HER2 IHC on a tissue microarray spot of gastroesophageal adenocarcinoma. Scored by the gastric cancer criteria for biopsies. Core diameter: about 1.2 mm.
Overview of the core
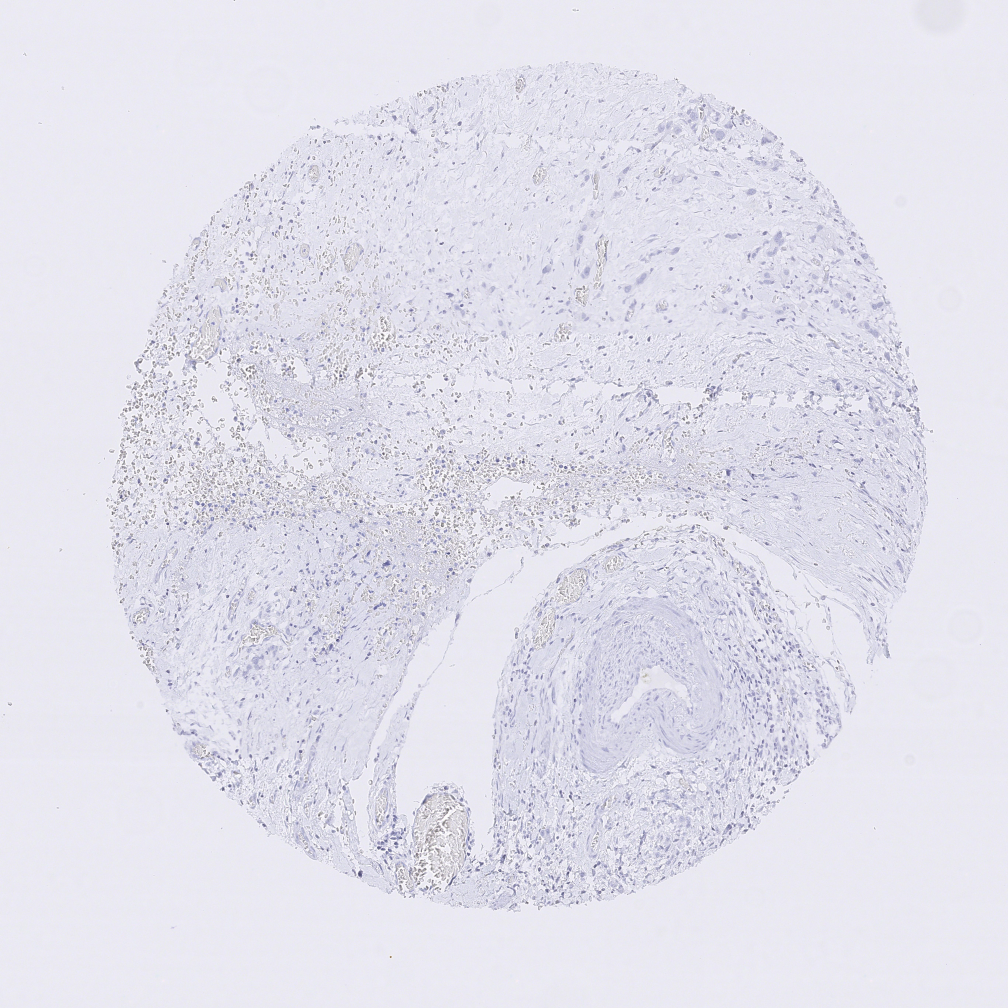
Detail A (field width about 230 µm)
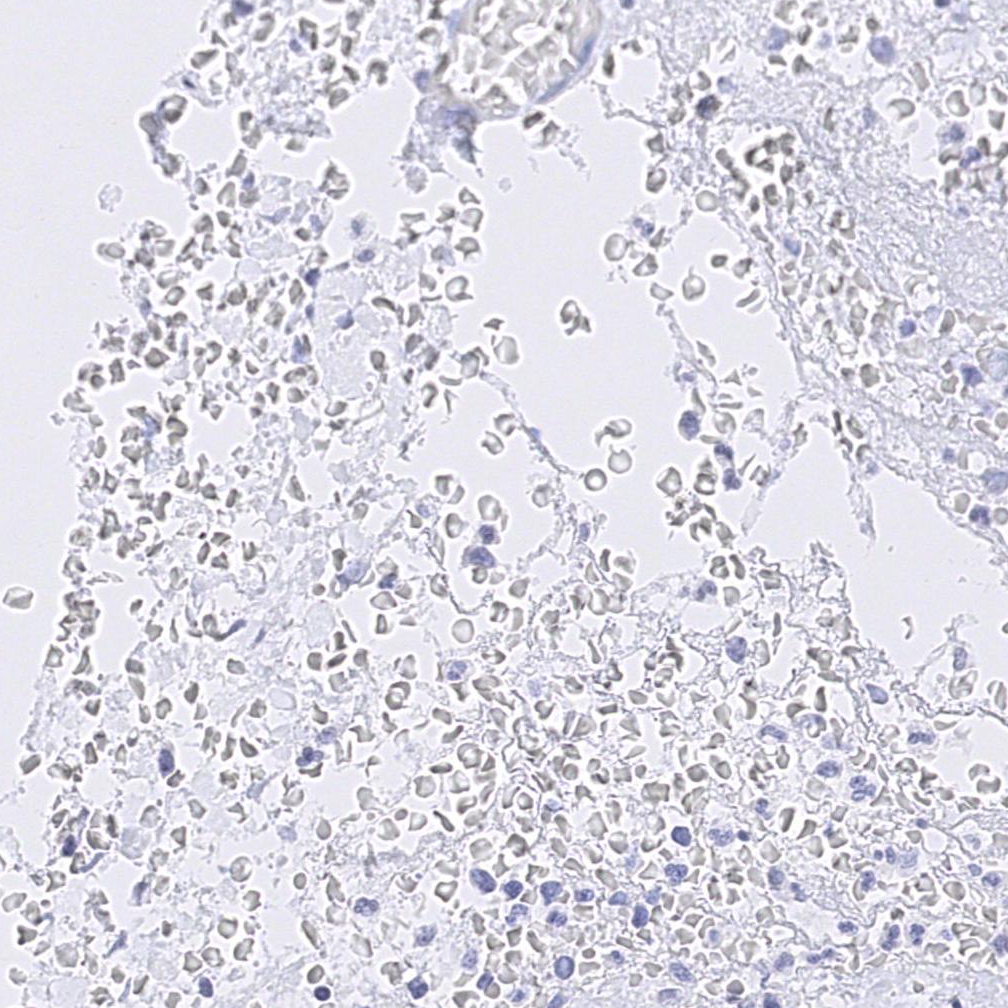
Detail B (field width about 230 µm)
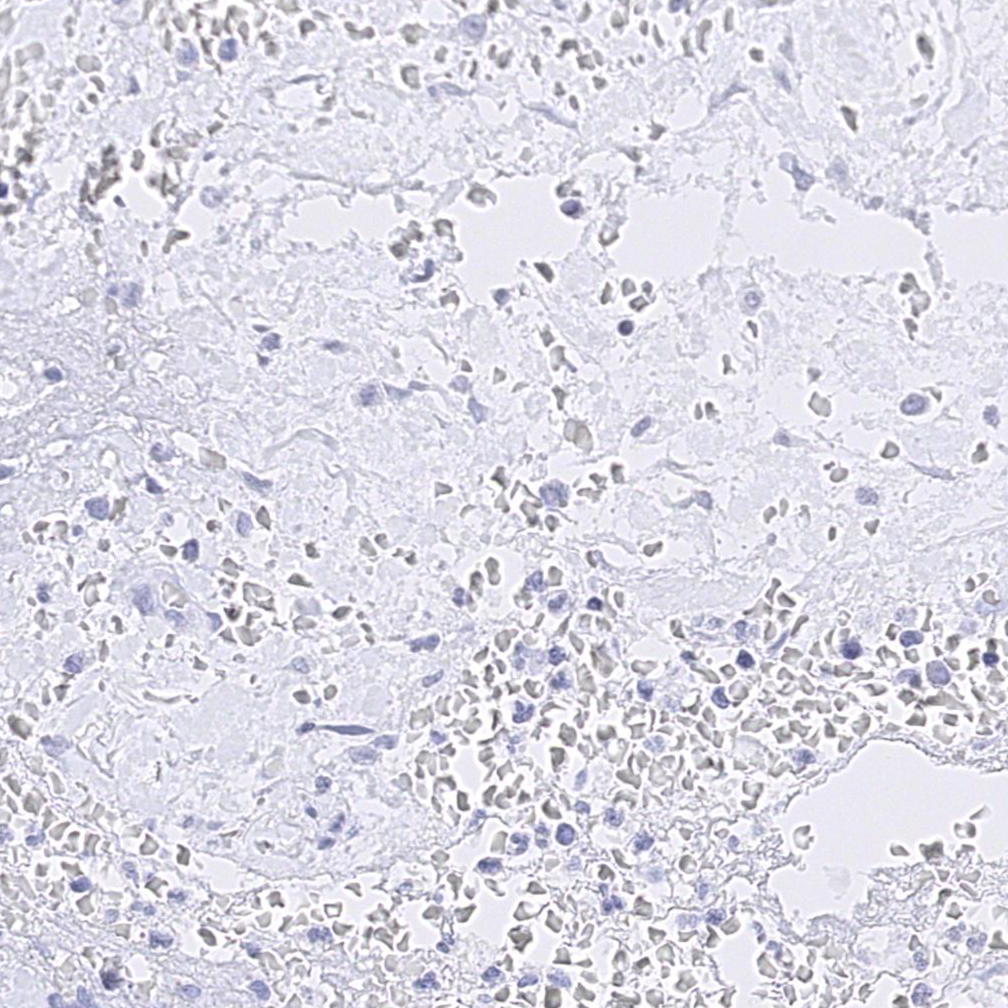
HER2 score: 0, negative. This score means no membrane staining, or staining in fewer than 5 tumor cells.